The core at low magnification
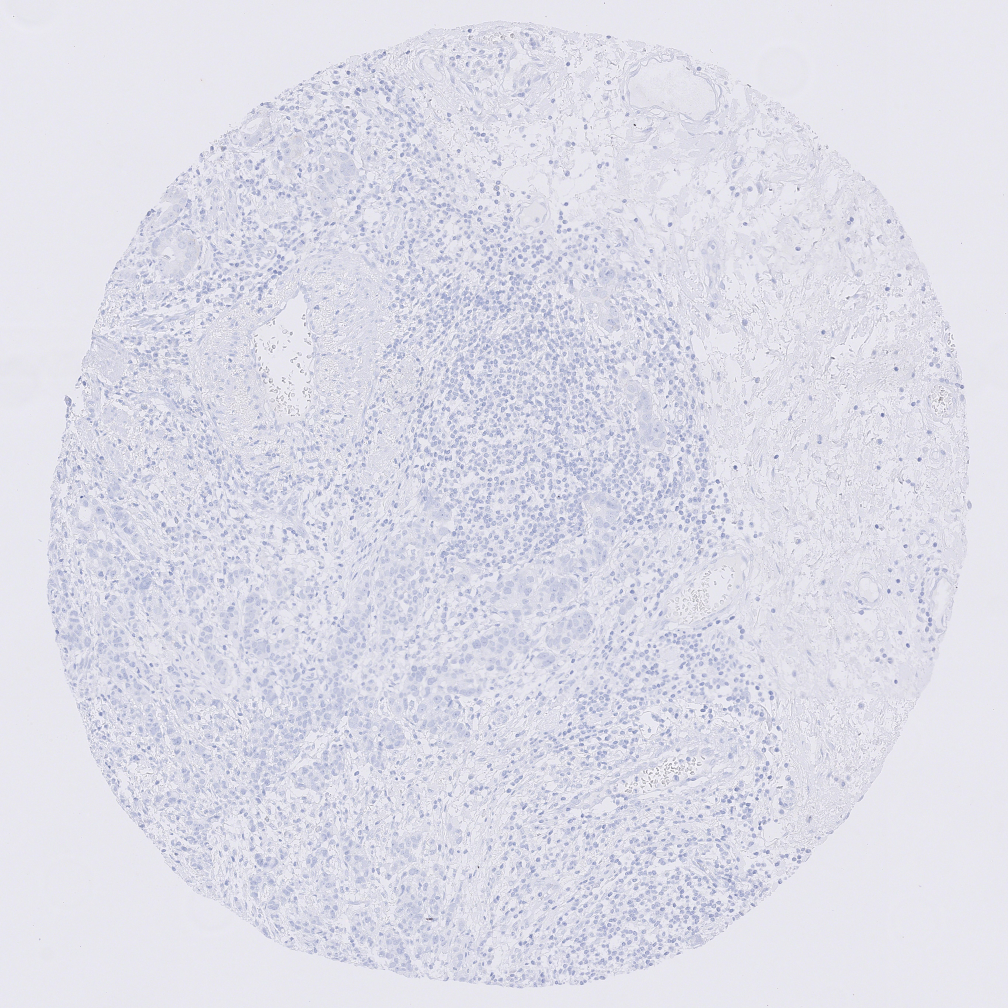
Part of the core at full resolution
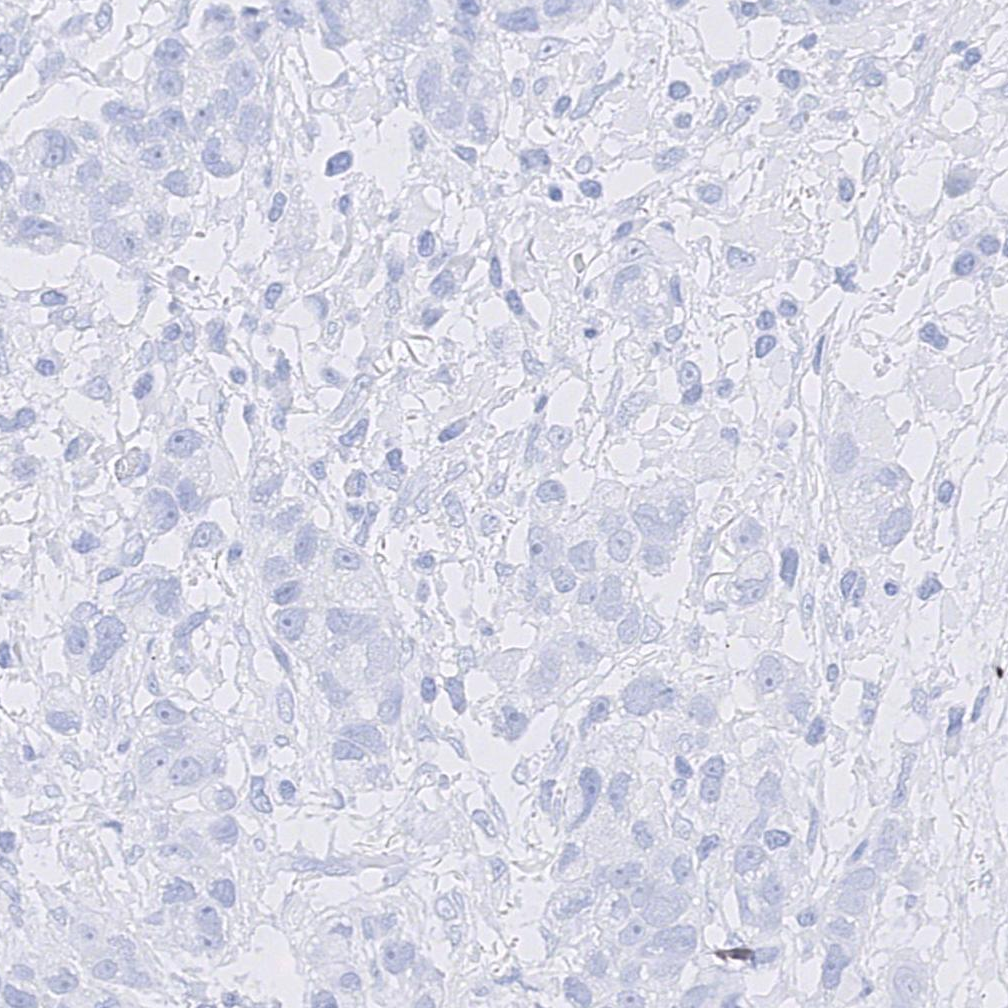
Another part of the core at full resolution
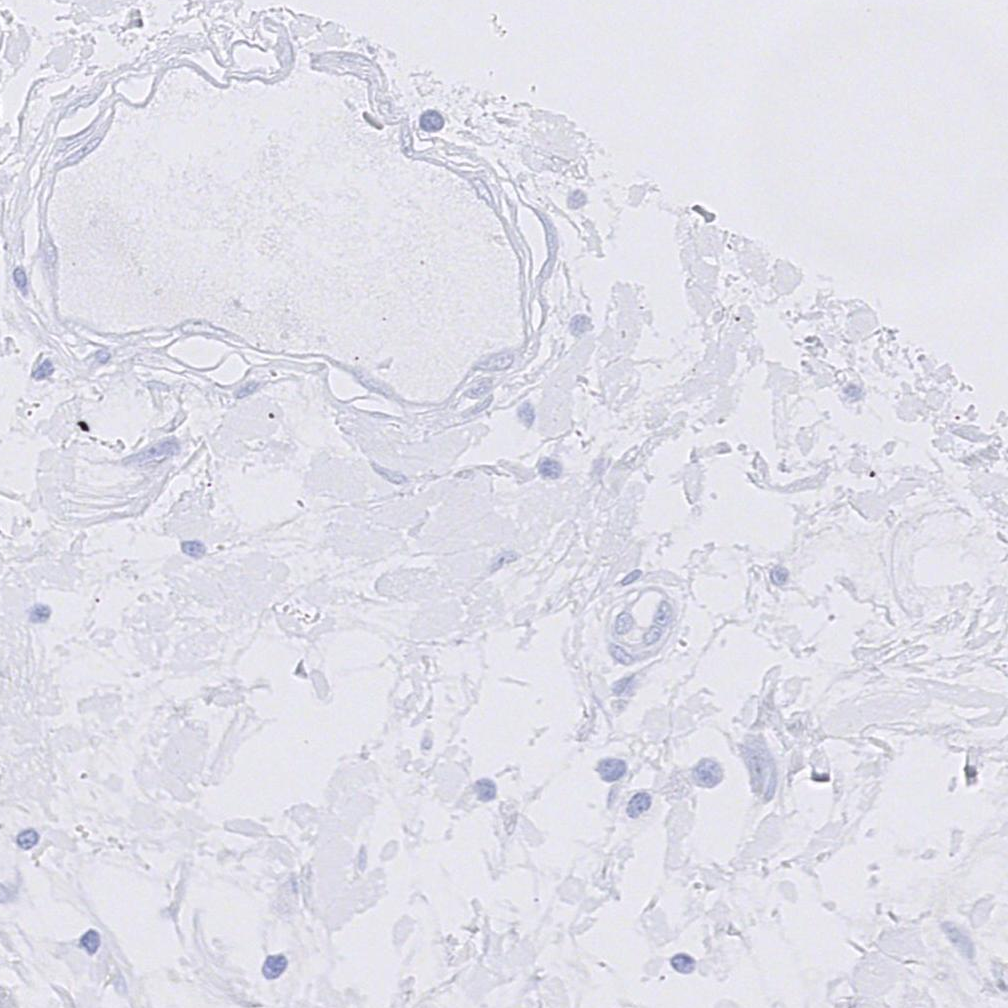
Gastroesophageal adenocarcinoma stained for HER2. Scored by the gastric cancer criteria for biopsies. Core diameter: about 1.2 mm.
HER2 IHC score: 0
Interpretation: negative